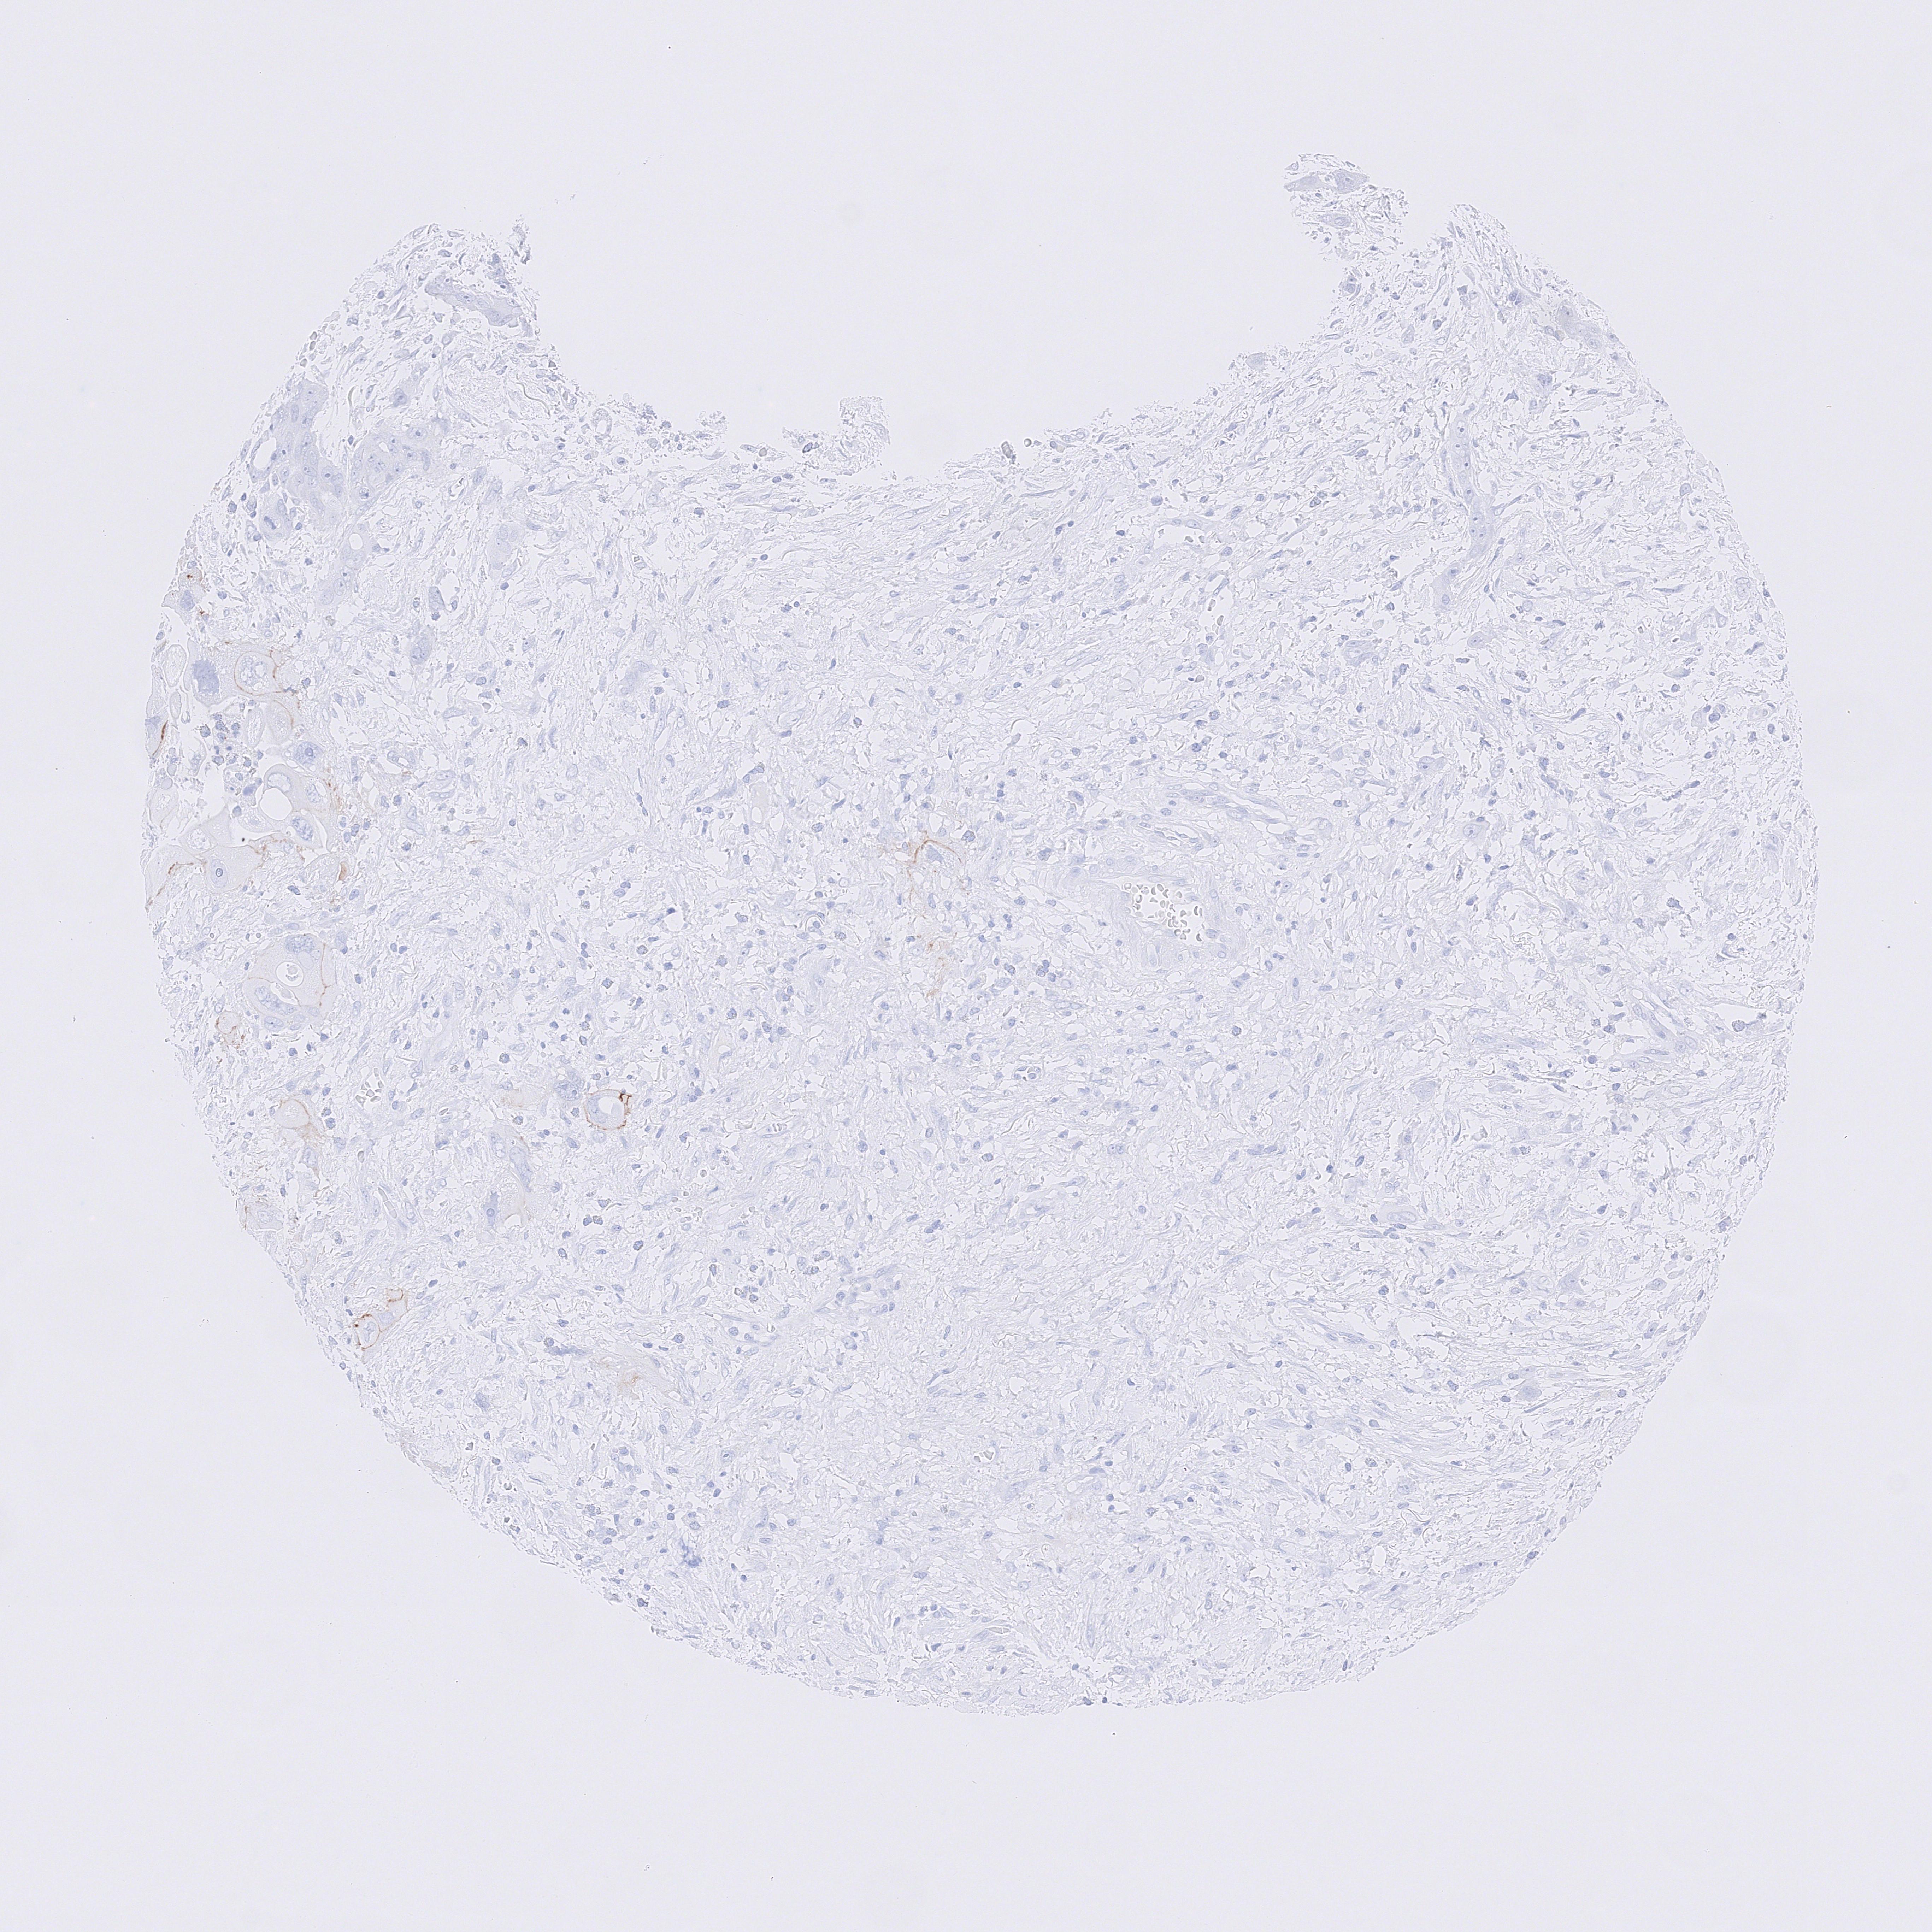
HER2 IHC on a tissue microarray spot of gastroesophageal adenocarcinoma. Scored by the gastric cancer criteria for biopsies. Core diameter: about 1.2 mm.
HER2 IHC score: 1+
Interpretation: negative